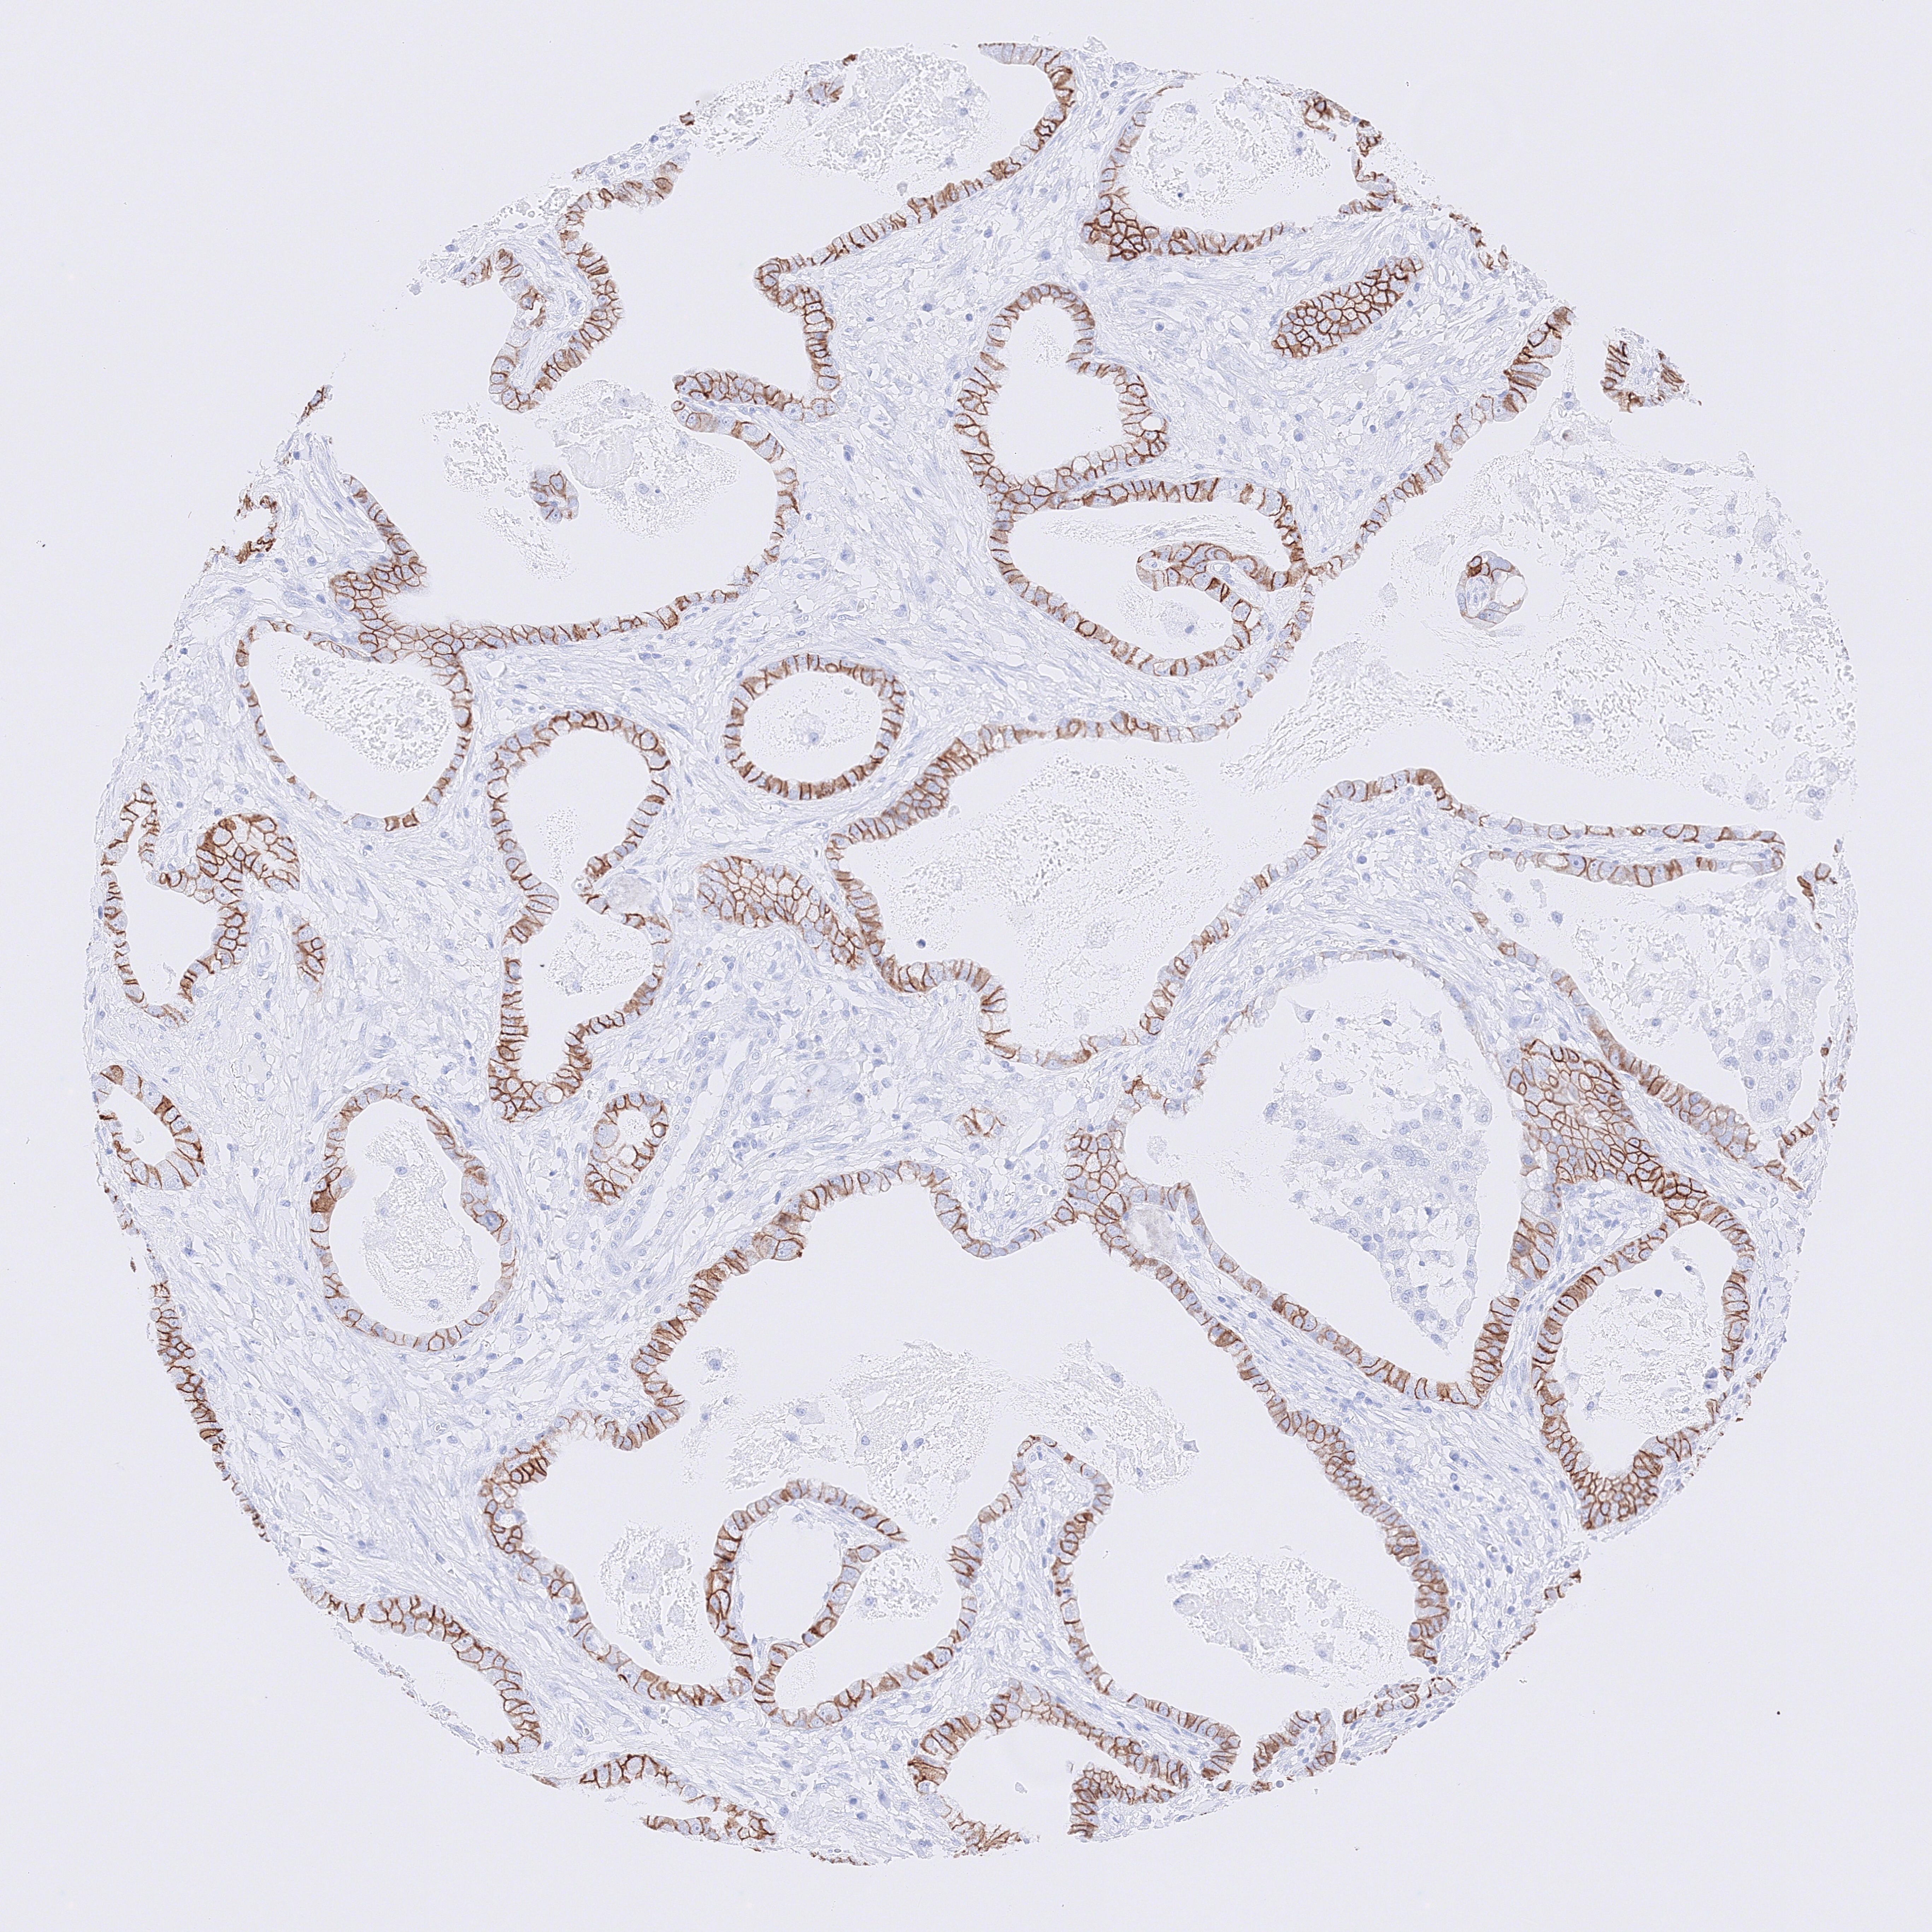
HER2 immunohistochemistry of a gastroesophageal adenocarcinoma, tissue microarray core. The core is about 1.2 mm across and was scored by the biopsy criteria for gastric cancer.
IHC score 3+, positive.